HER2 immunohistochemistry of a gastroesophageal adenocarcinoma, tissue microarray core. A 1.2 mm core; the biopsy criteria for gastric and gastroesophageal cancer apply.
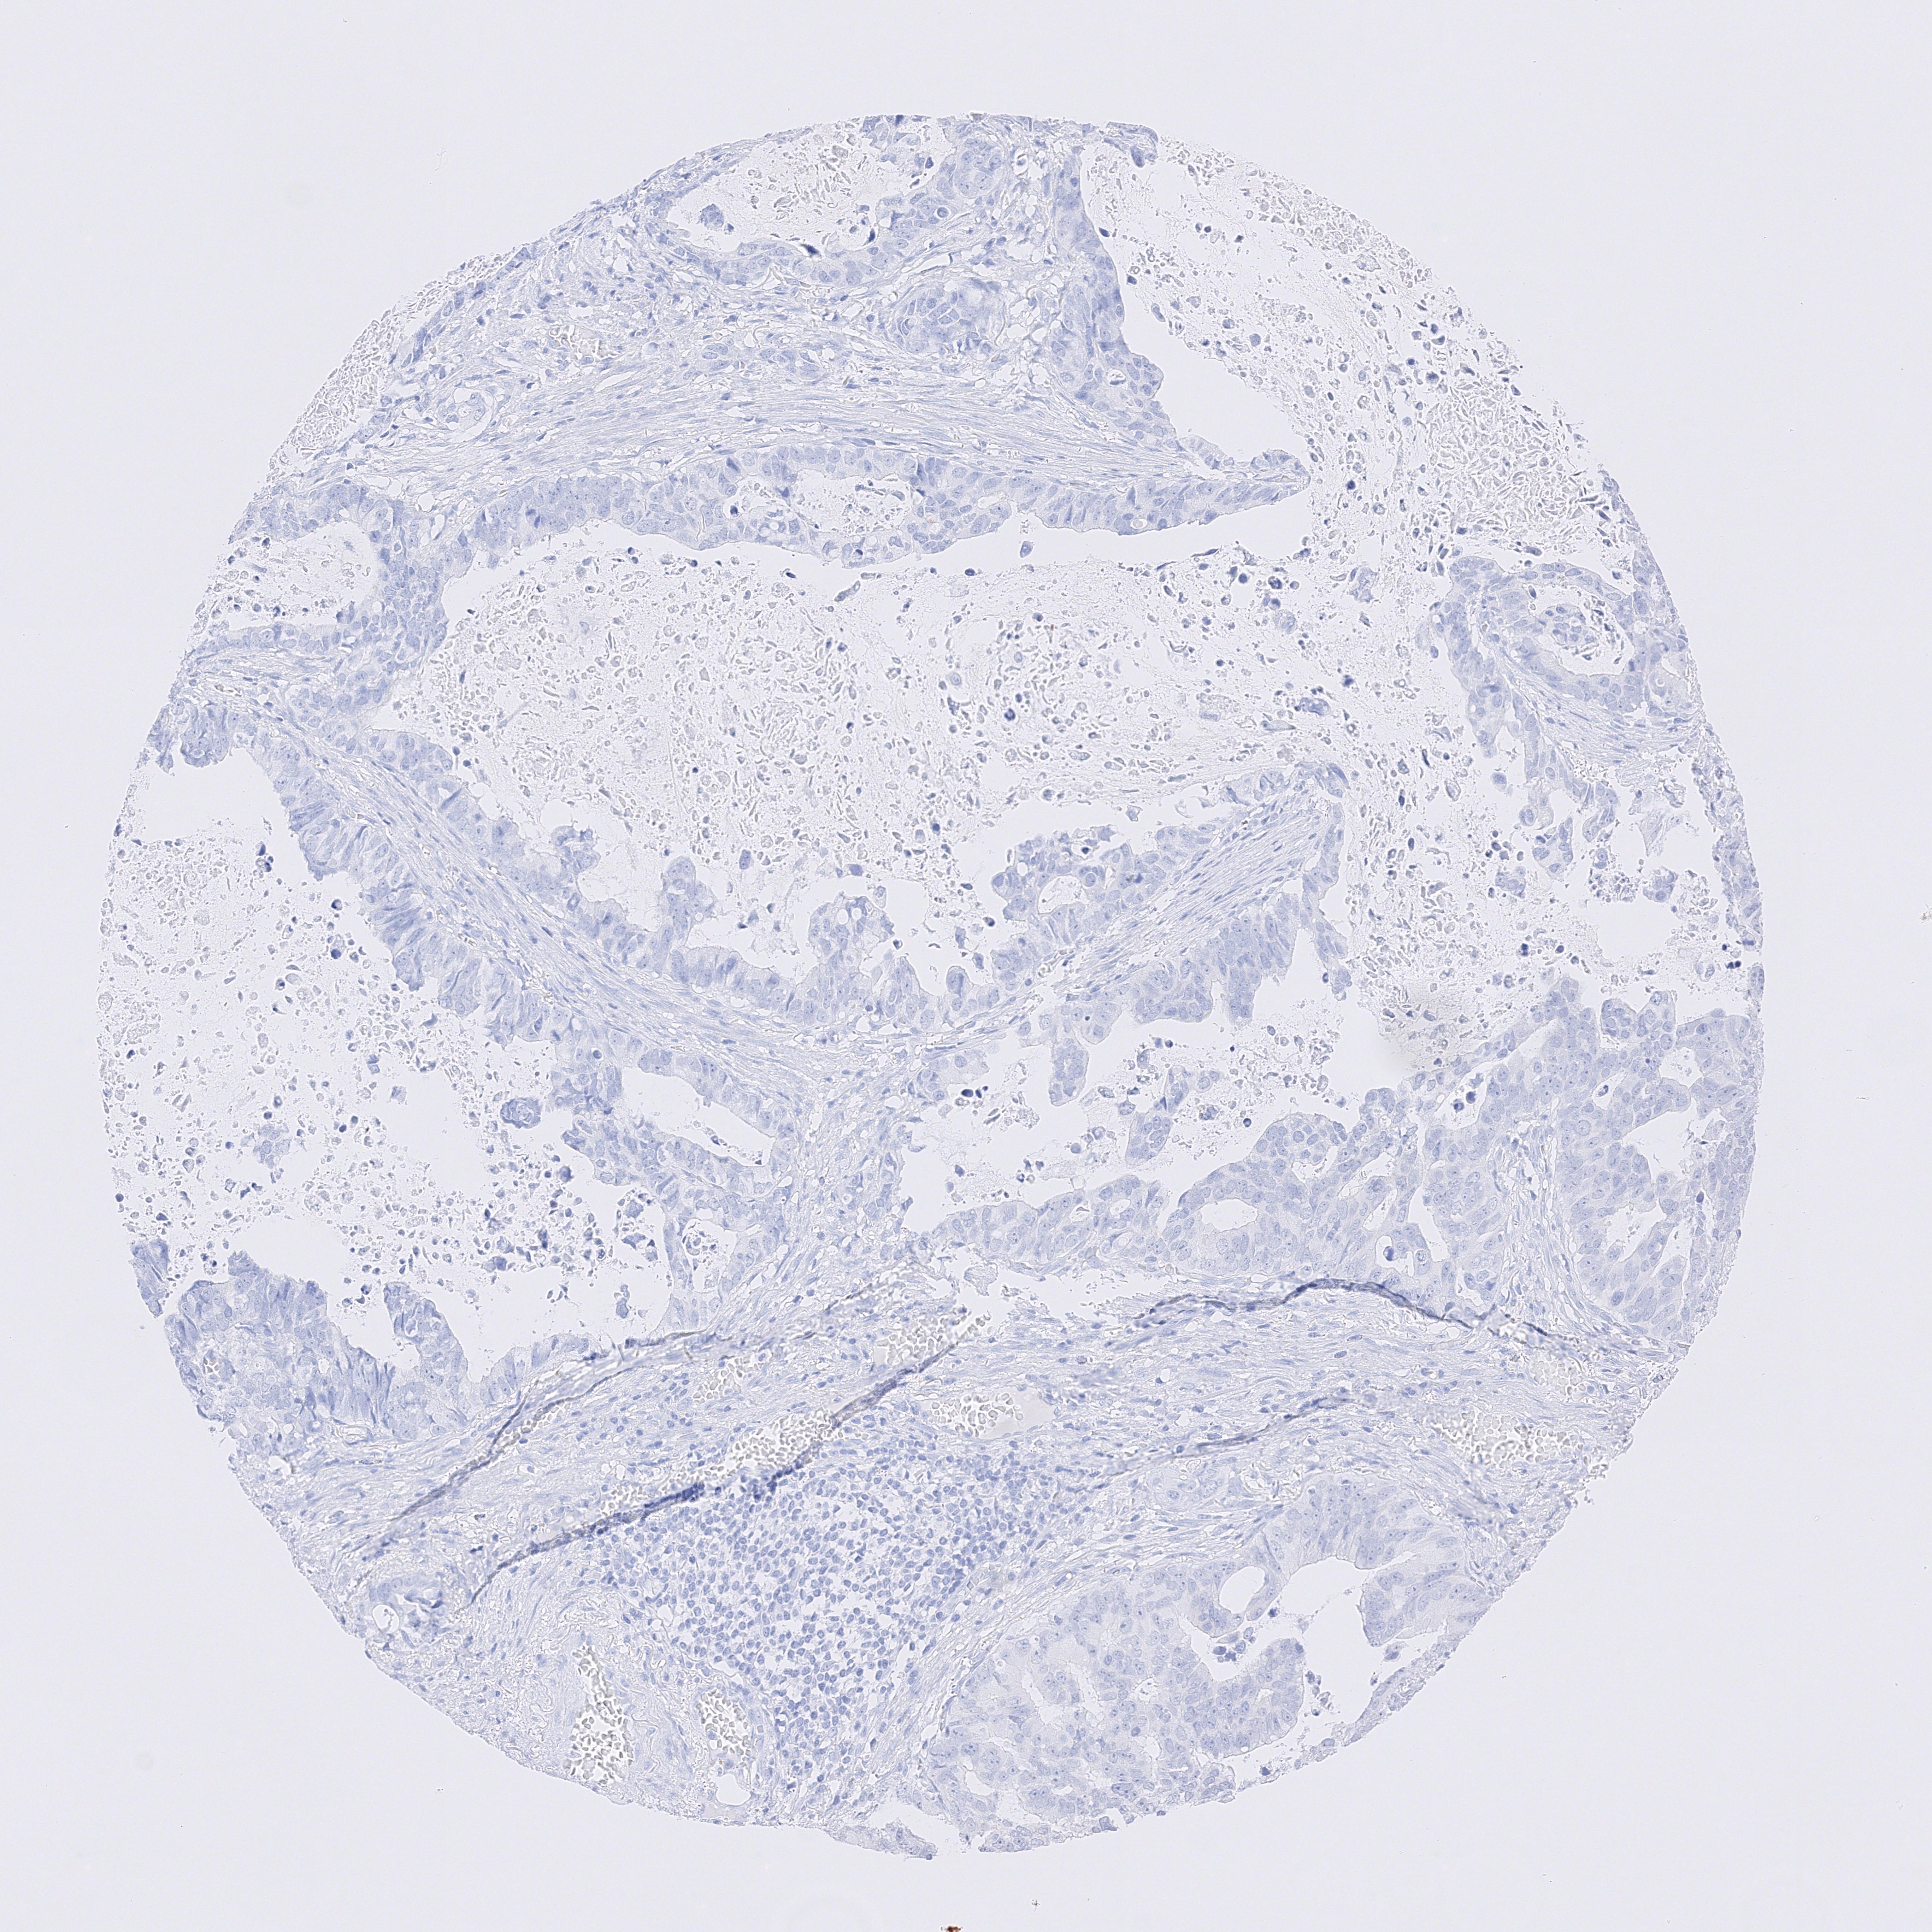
HER2 score 0, negative.